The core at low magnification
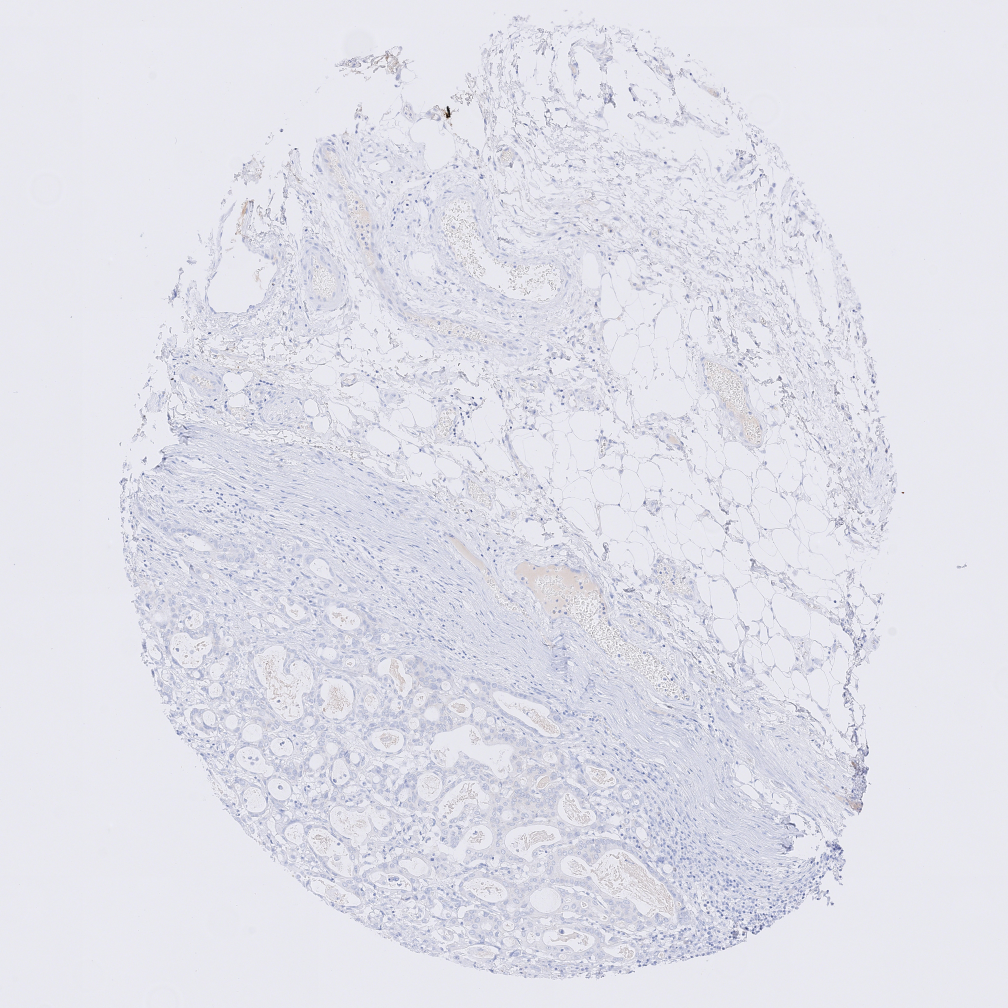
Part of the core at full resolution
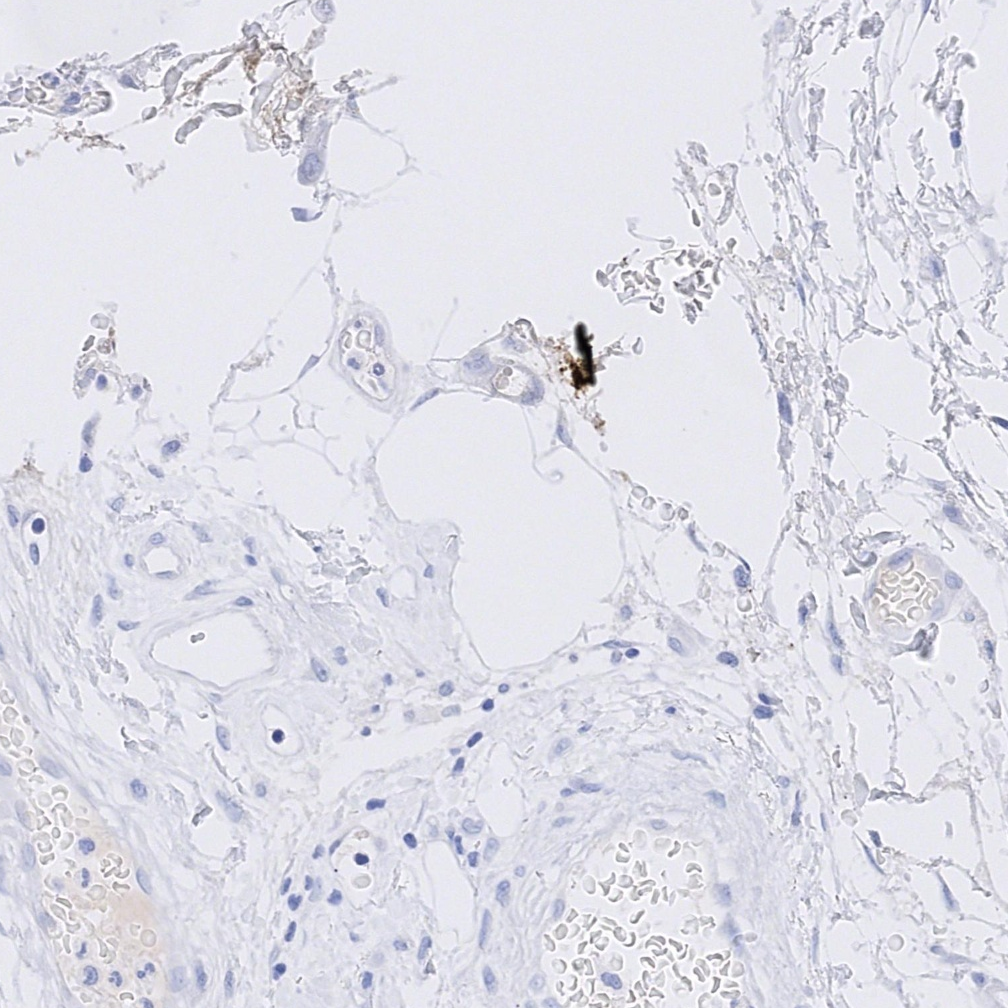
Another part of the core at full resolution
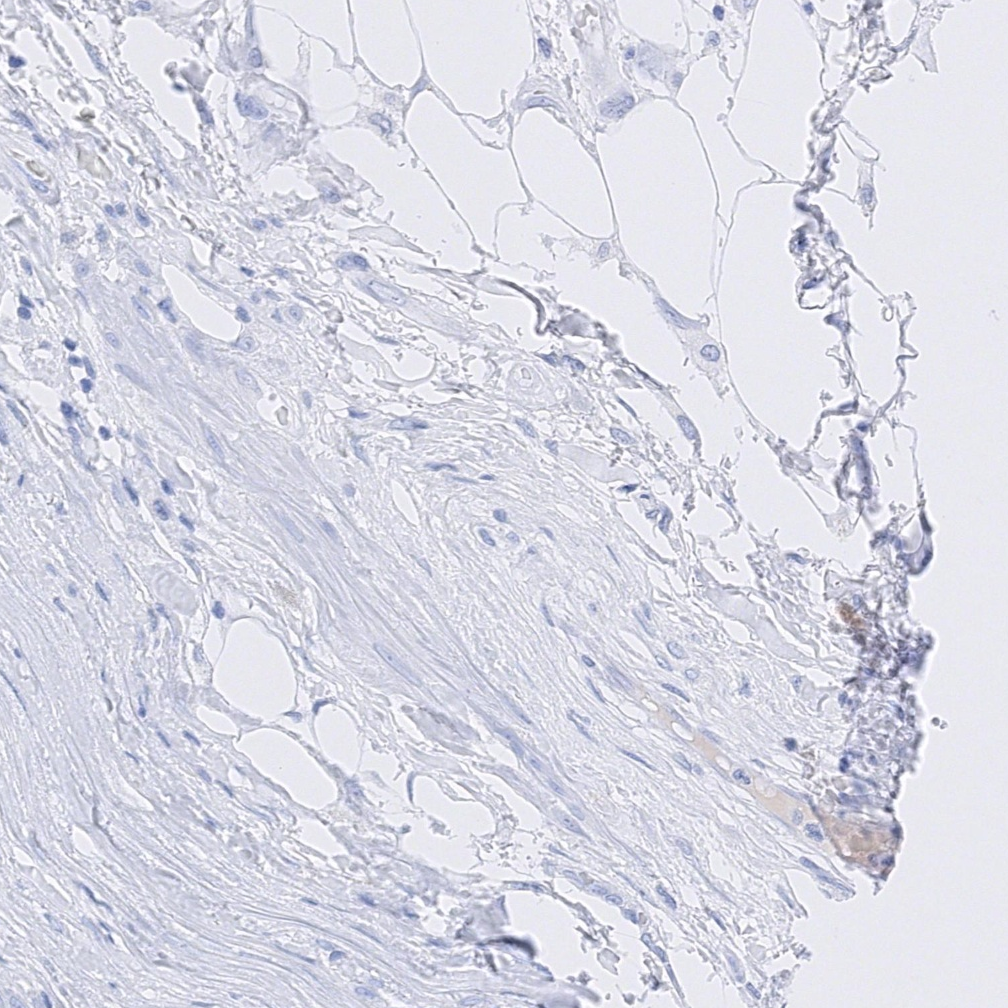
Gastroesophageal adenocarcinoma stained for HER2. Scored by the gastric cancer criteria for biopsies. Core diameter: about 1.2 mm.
HER2 status: negative